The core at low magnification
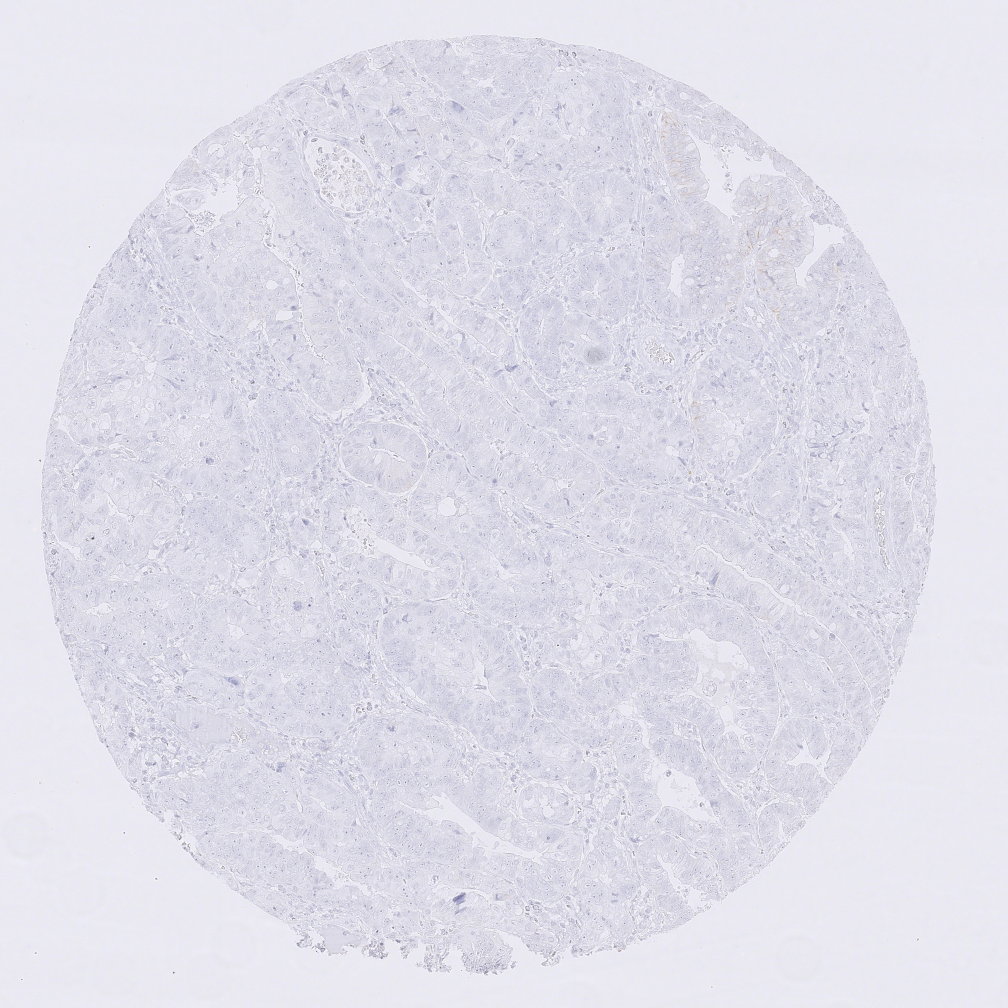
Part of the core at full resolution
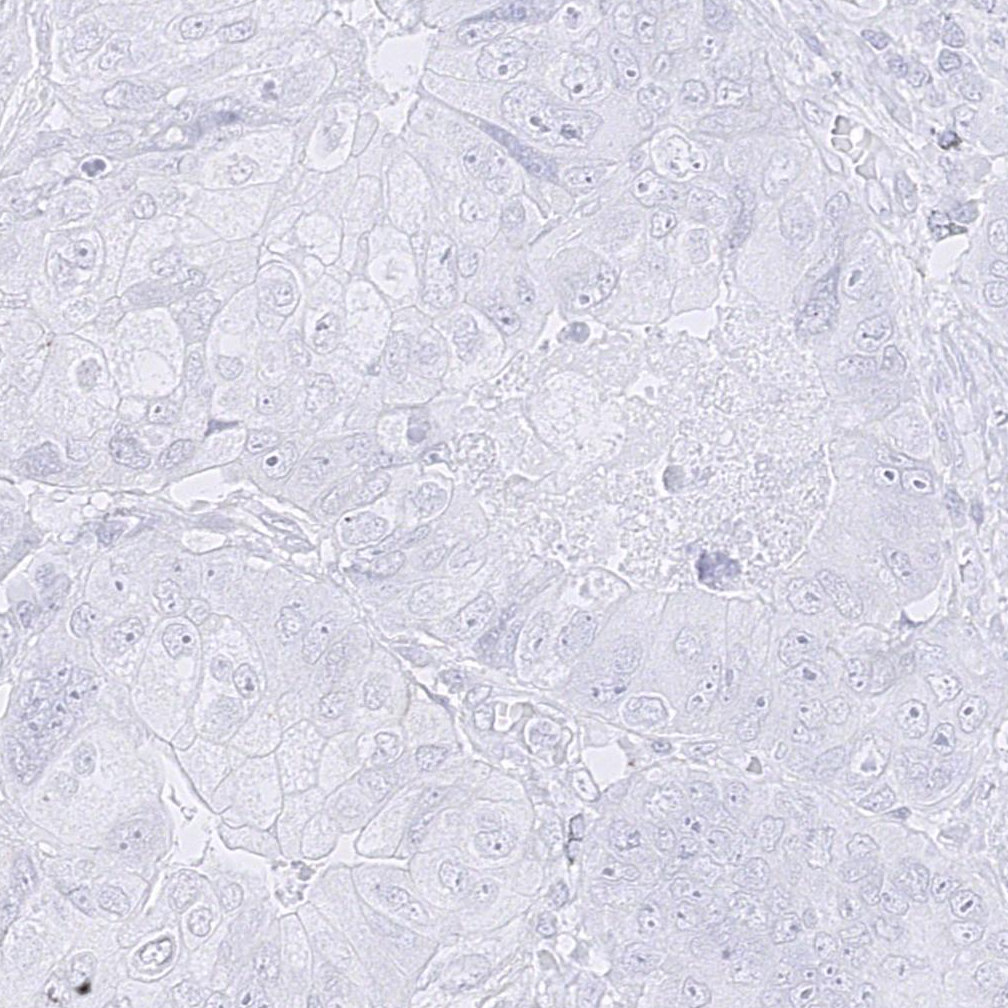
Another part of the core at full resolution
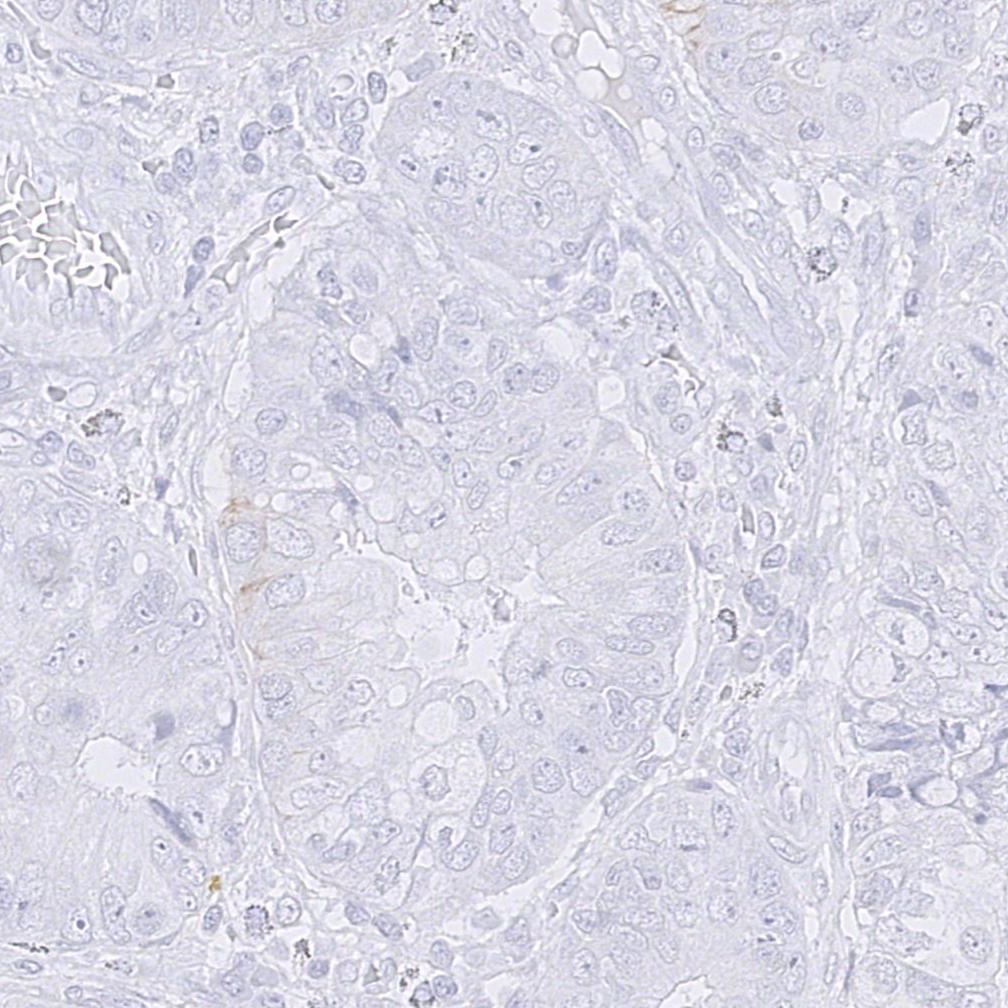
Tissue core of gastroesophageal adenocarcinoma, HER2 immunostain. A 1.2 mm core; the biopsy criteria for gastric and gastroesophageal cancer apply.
HER2 IHC score: 0
Interpretation: negative